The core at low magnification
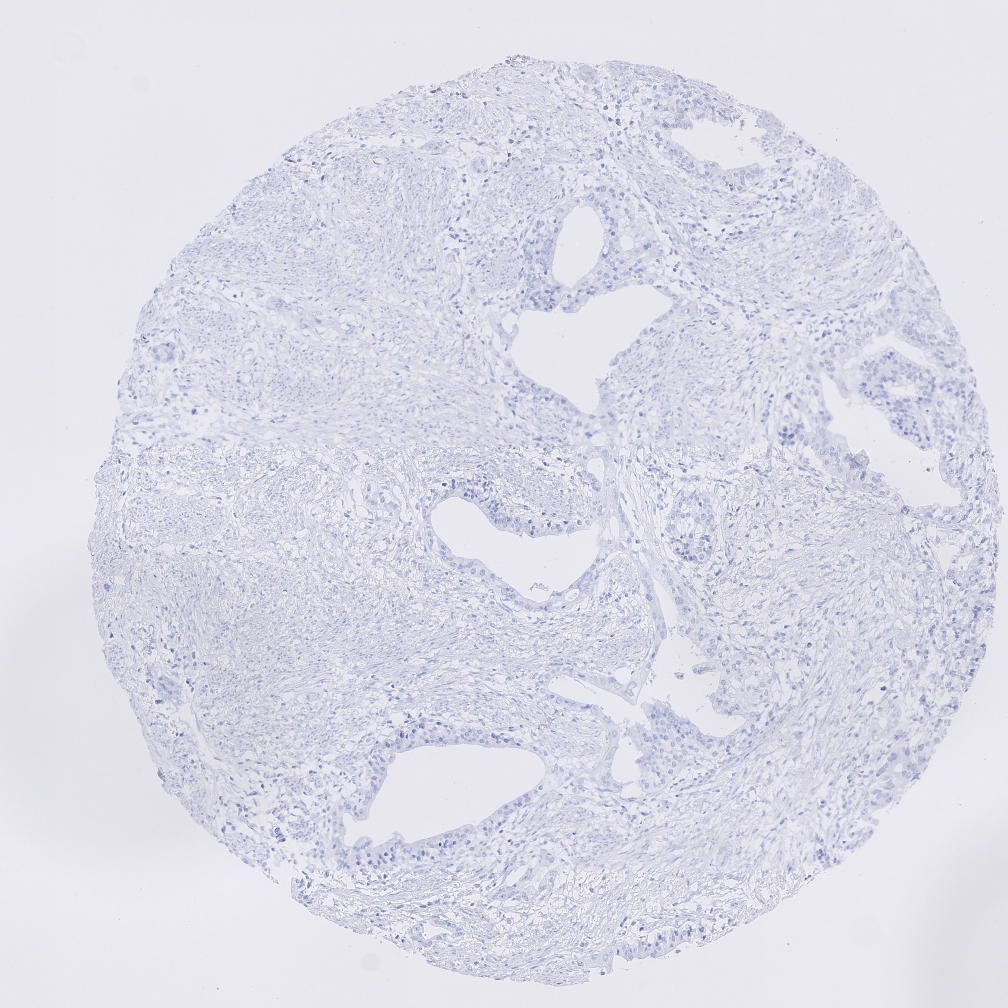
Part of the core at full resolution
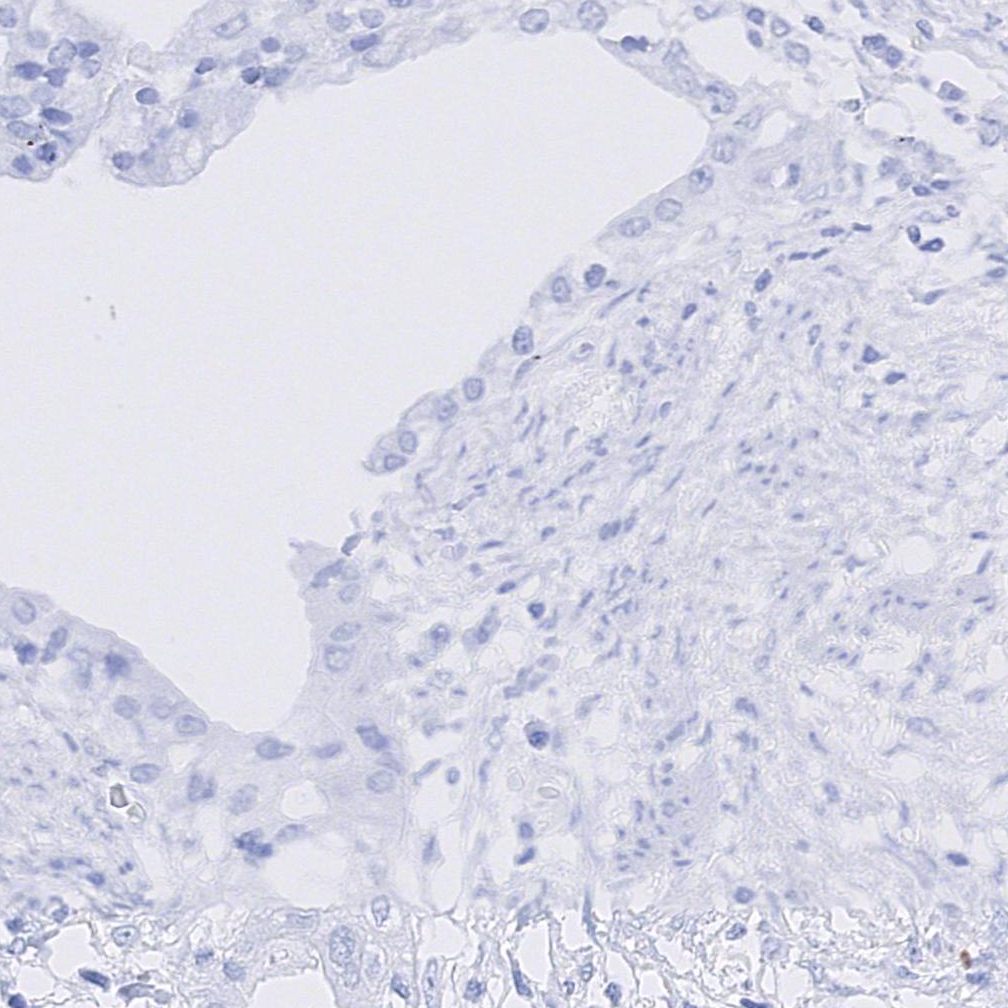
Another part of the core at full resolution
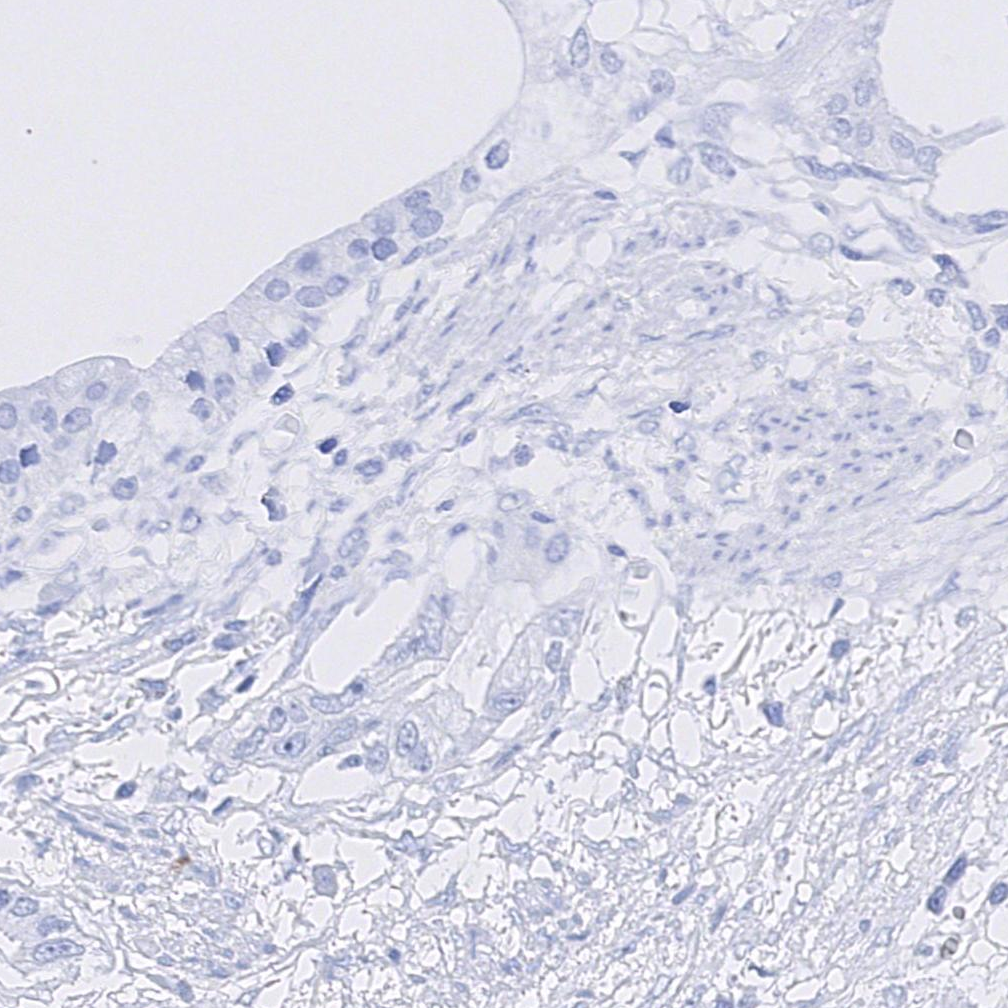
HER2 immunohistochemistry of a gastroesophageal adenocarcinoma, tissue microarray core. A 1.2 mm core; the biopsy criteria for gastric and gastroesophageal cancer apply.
HER2 IHC score: 0
Interpretation: negative